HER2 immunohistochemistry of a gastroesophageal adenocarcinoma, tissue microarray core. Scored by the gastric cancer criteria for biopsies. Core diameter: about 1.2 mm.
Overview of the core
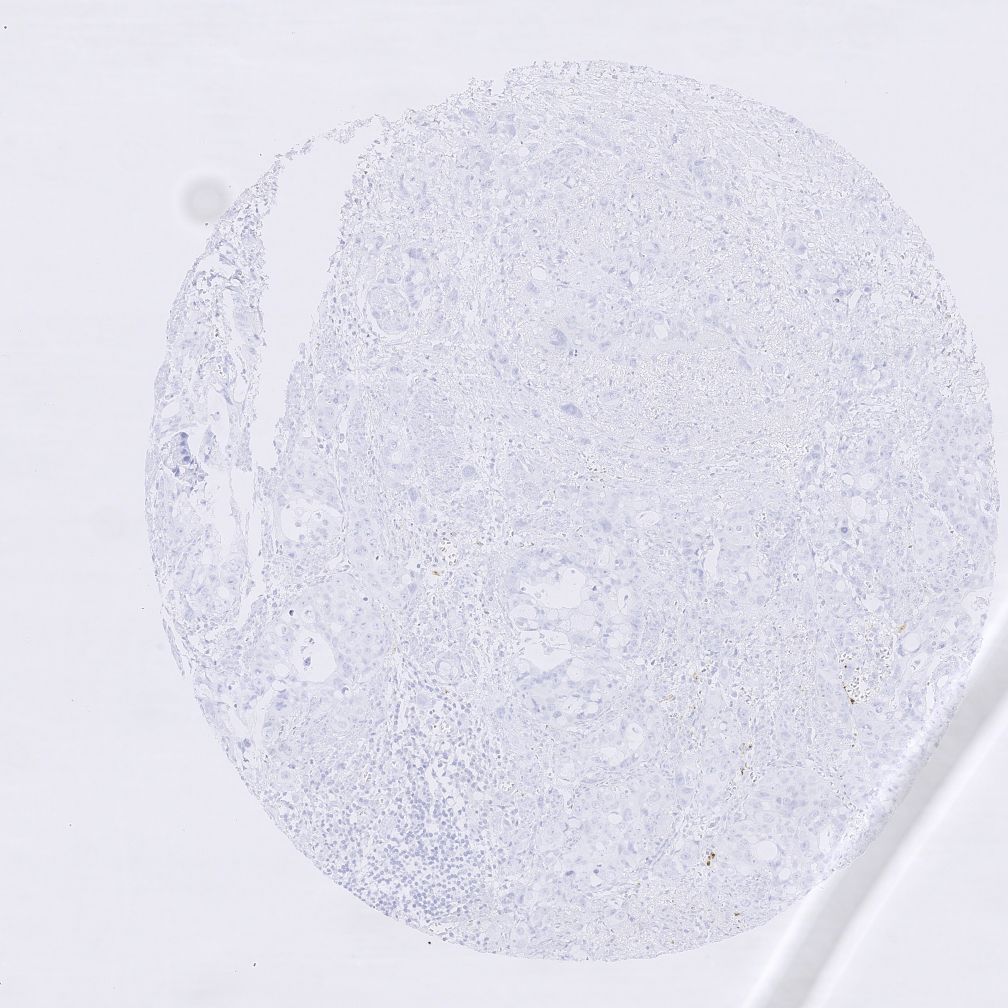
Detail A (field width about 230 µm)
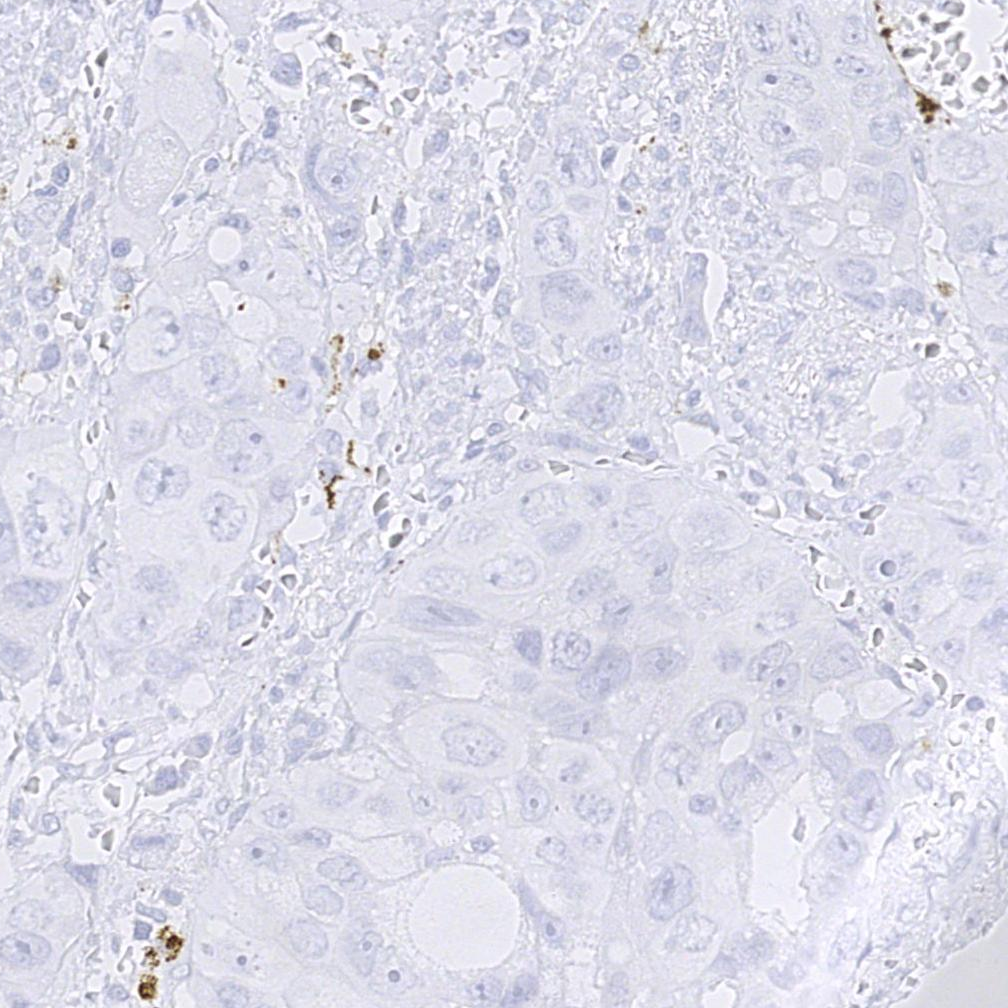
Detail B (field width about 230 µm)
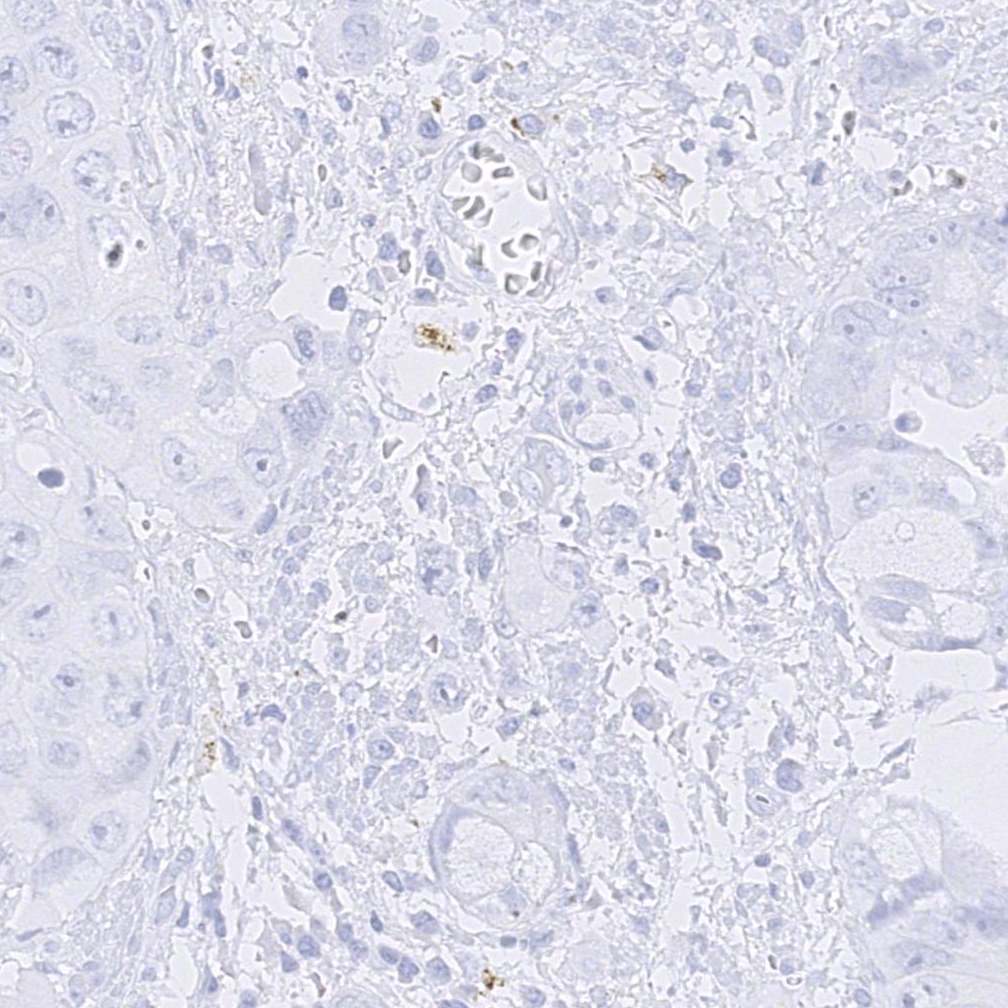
IHC score: 0
Interpretation: negative